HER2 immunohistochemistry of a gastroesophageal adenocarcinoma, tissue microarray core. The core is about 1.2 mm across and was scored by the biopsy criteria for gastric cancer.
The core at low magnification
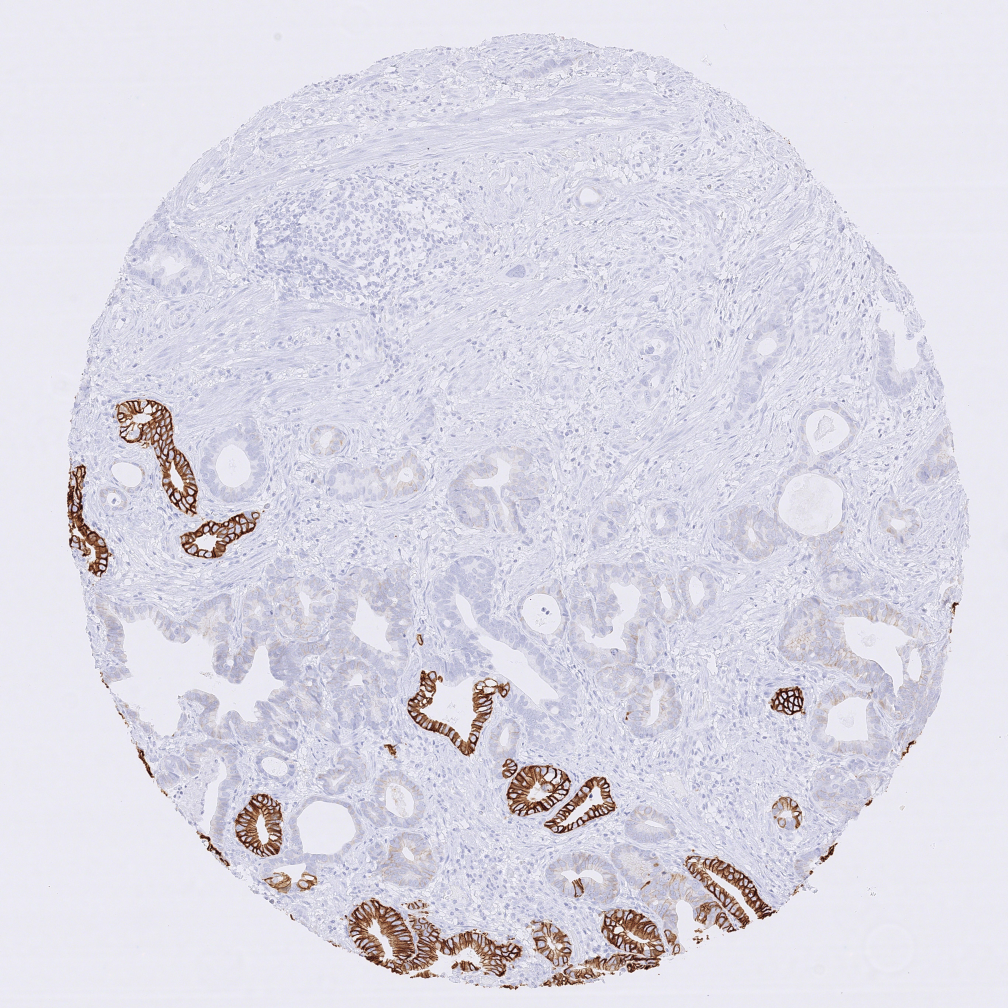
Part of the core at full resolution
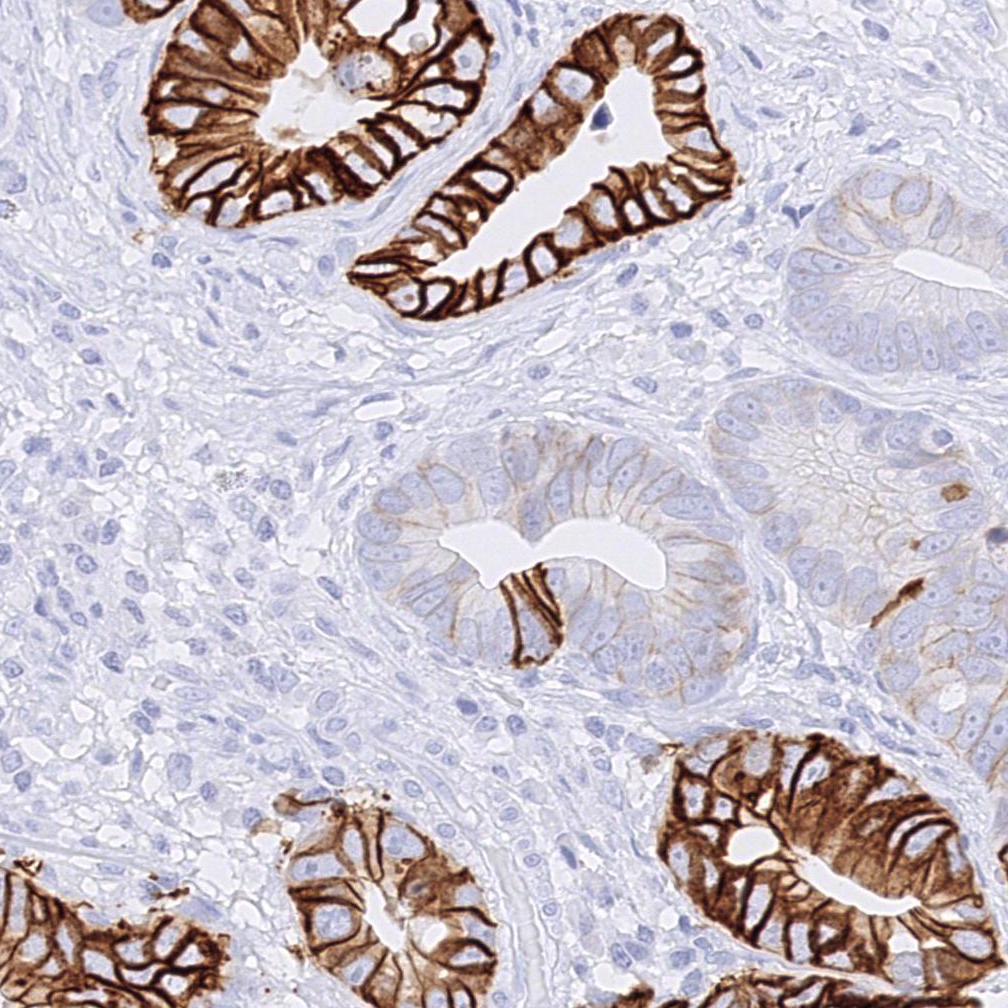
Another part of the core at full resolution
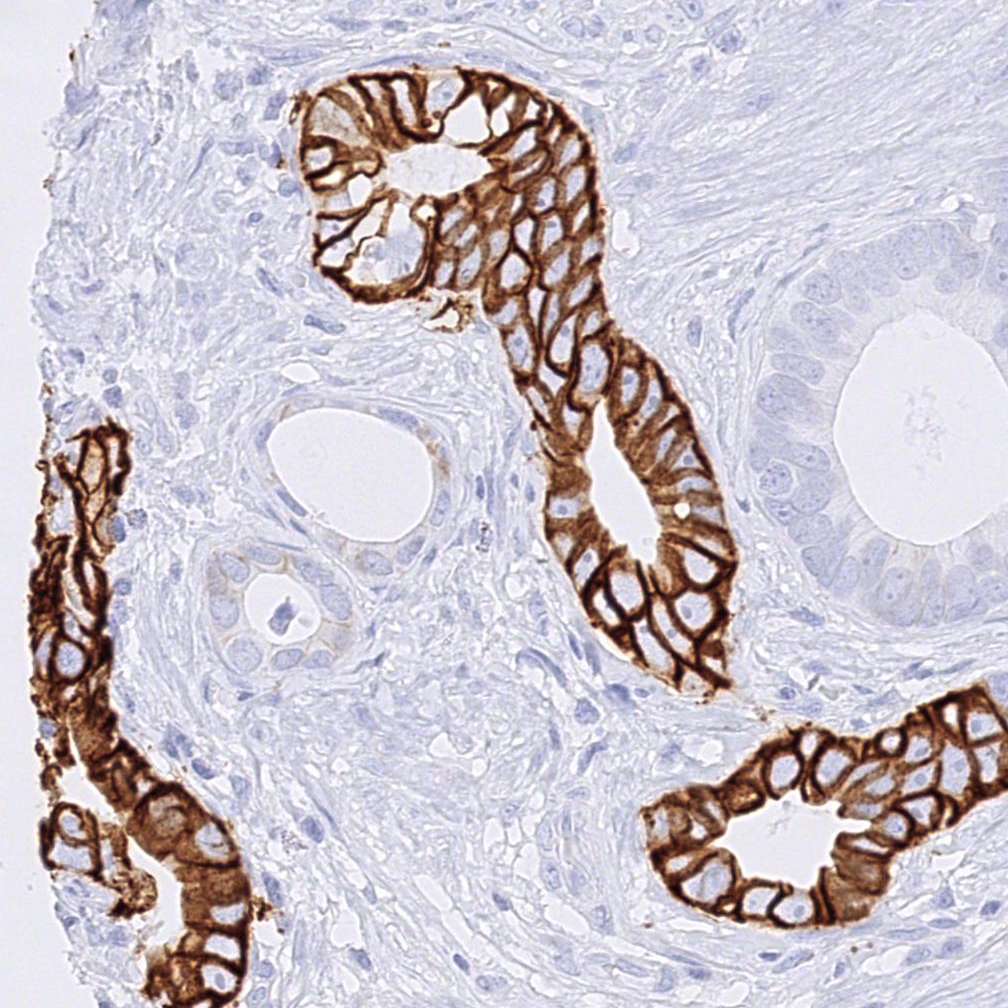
HER2 IHC score: 3+, positive. This score means strong complete, basolateral or lateral membrane staining in a group of at least 5 tumor cells.